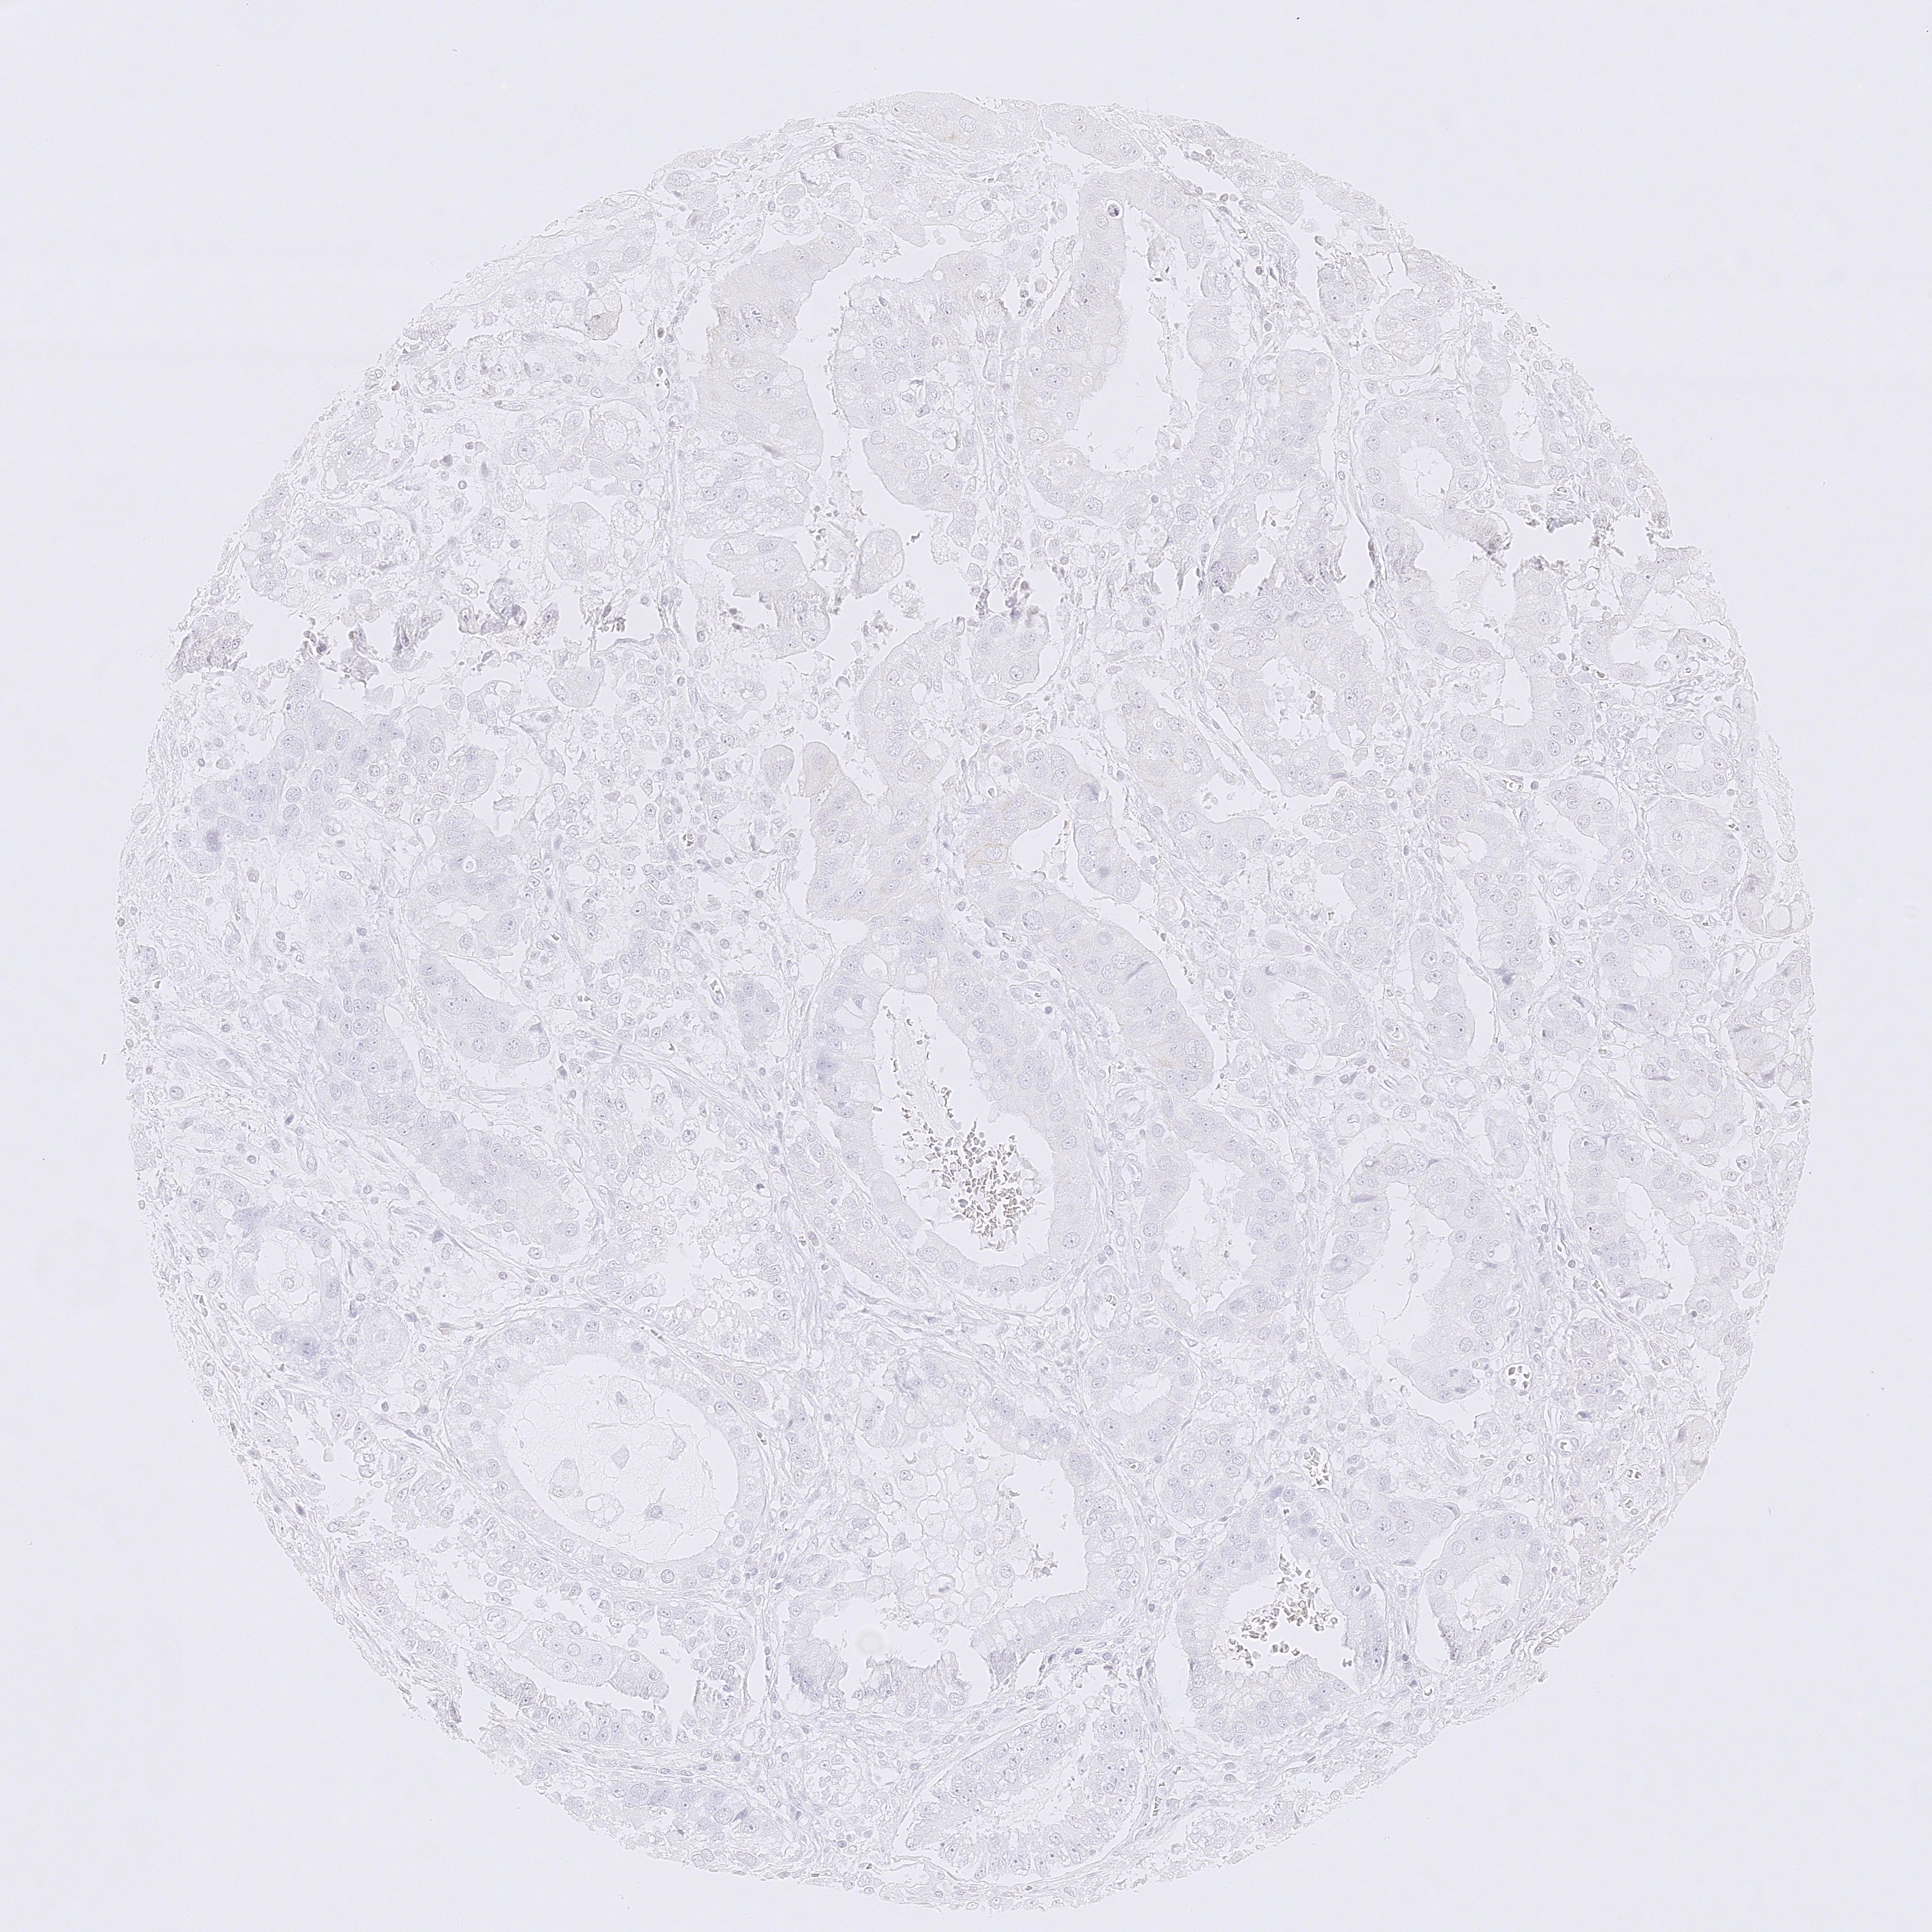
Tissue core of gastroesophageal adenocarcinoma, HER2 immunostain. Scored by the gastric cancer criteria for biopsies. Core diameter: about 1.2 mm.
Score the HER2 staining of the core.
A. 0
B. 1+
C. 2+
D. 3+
A. 0